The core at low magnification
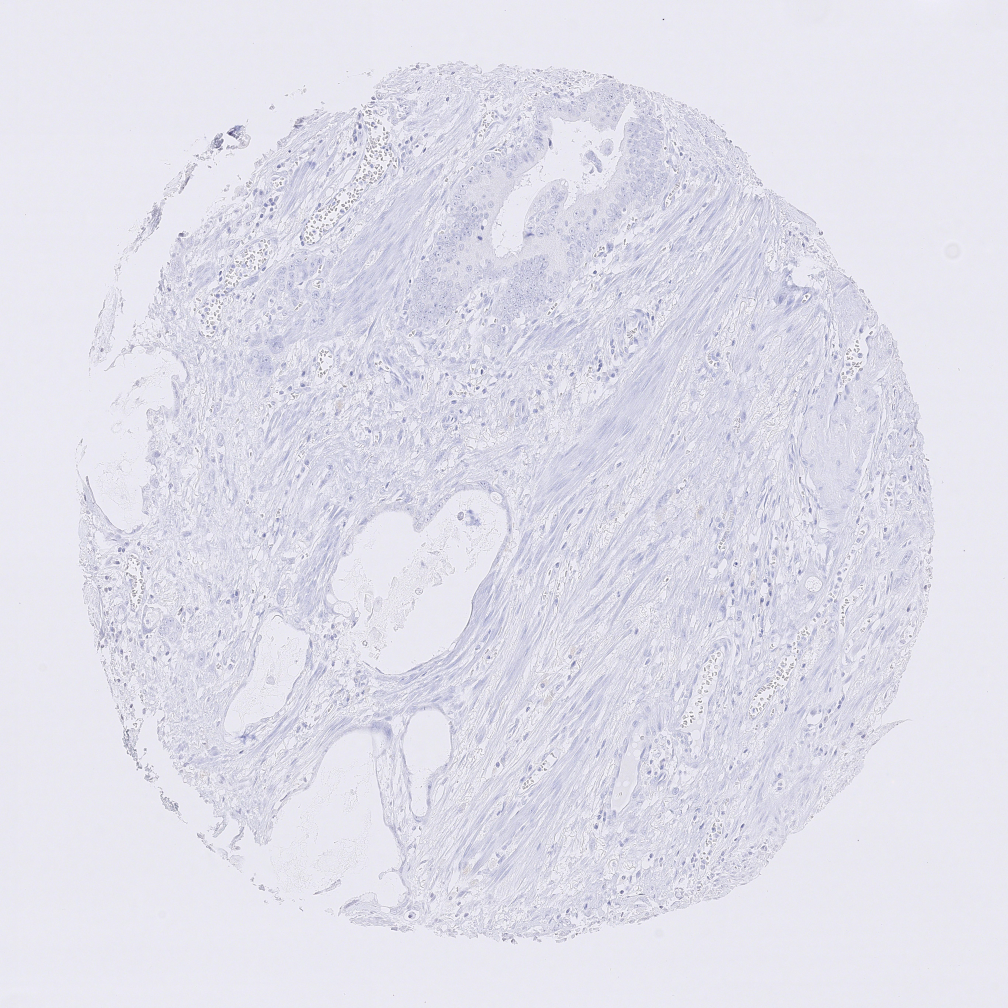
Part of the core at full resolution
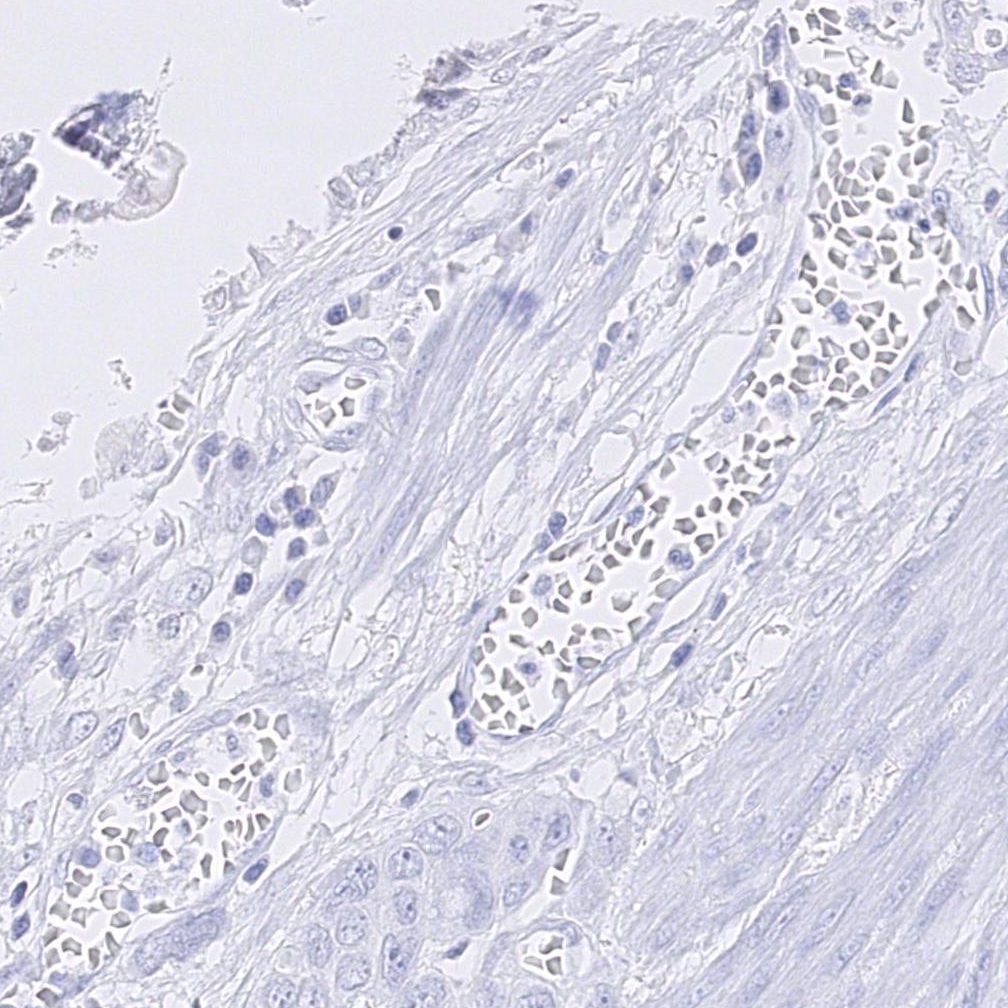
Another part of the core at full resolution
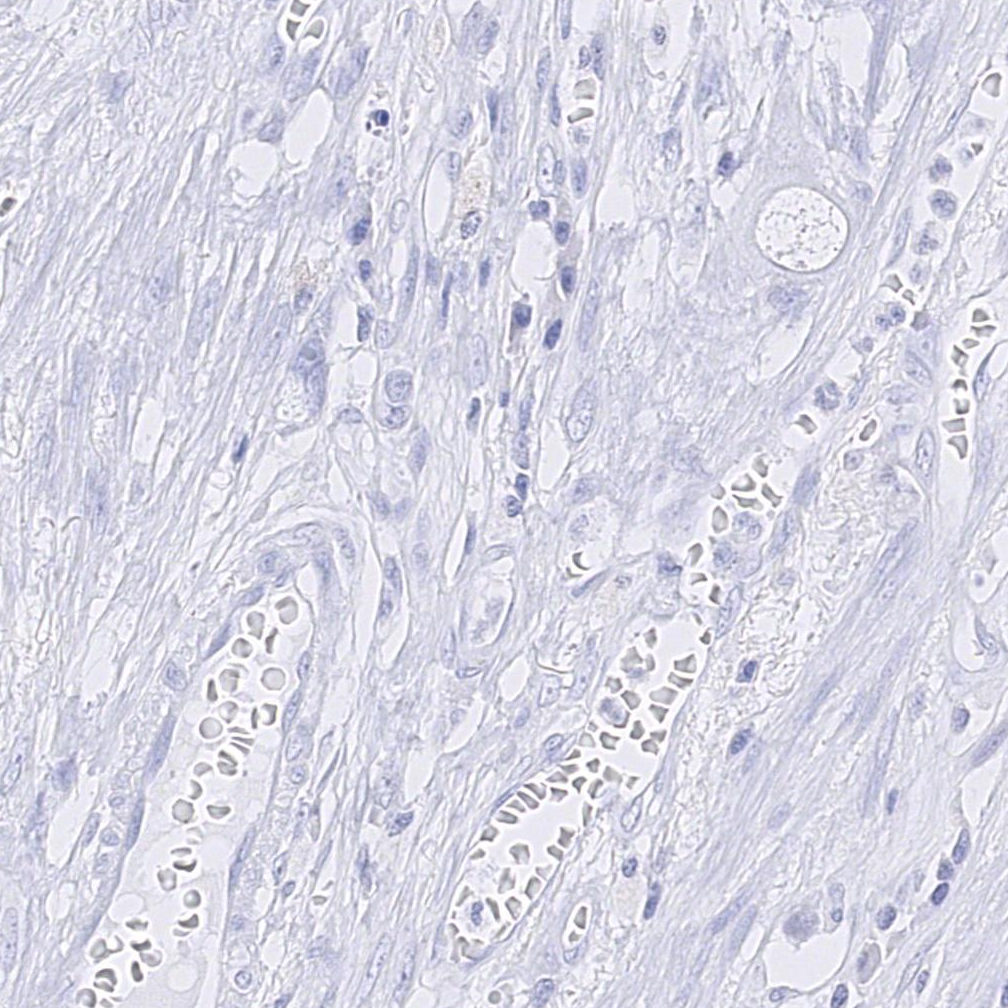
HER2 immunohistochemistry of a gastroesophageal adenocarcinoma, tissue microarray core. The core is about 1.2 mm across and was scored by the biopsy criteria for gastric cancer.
HER2 score: 0 (negative).